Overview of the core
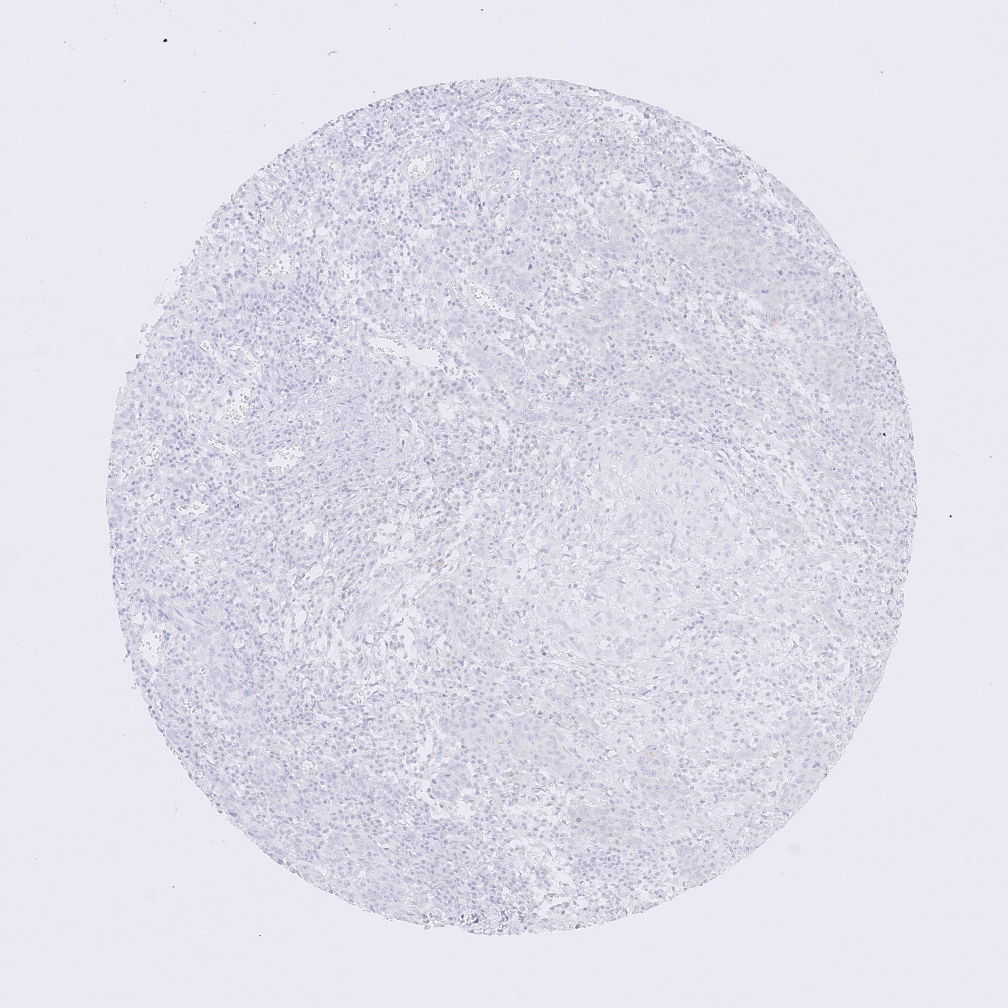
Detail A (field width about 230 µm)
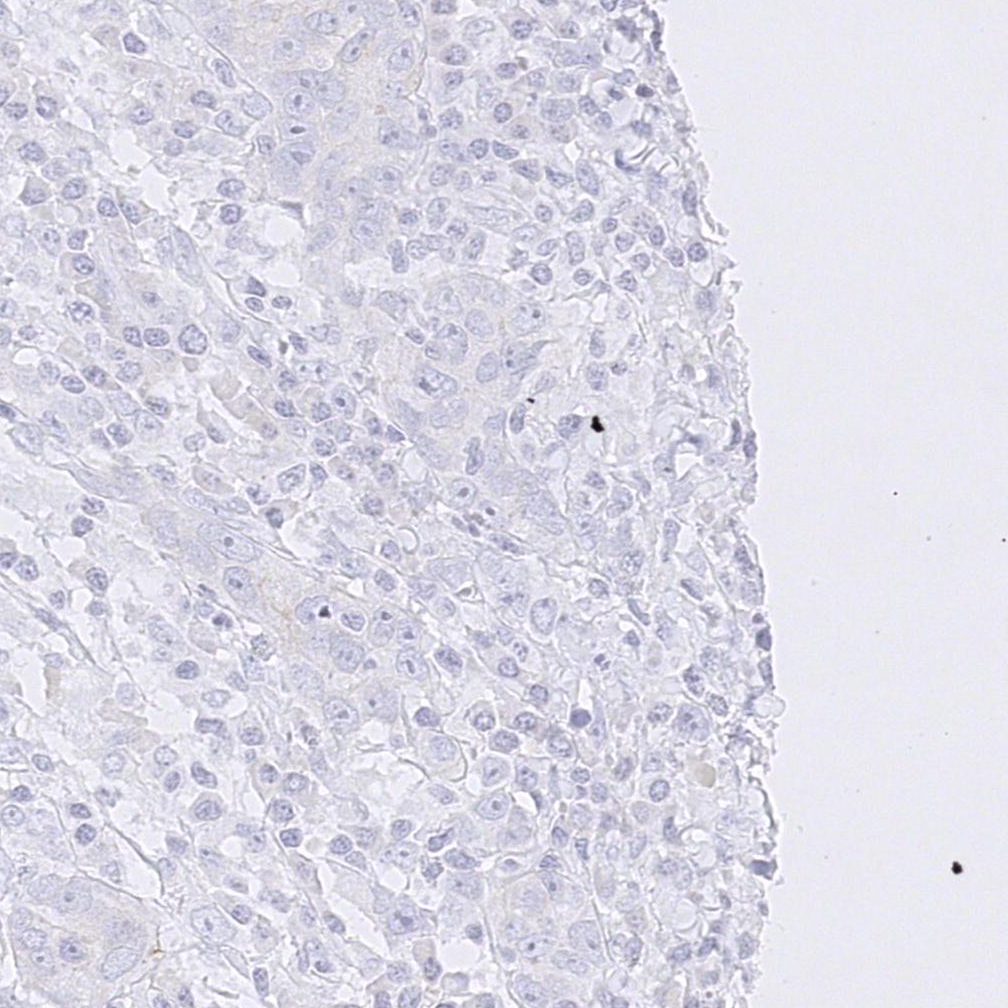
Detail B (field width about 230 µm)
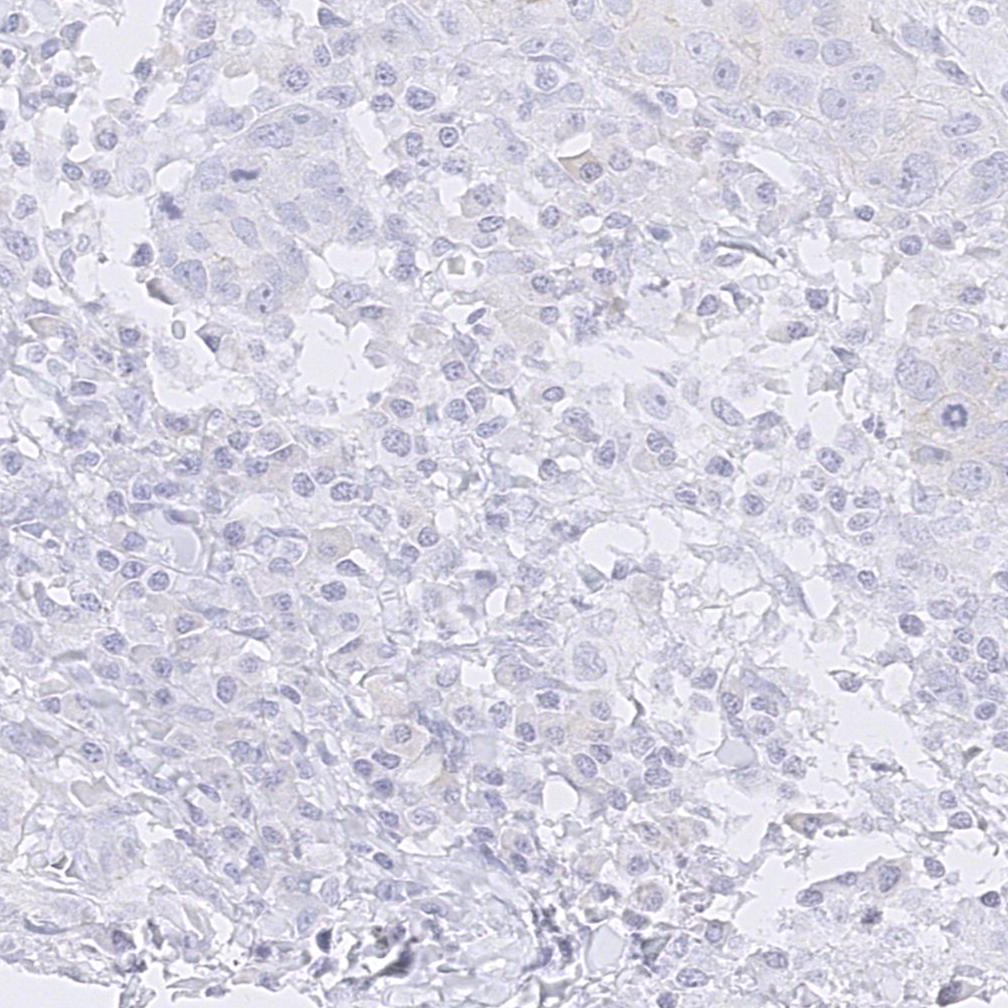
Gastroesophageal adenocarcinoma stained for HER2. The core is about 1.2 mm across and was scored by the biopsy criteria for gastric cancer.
HER2 score: 0 (negative).